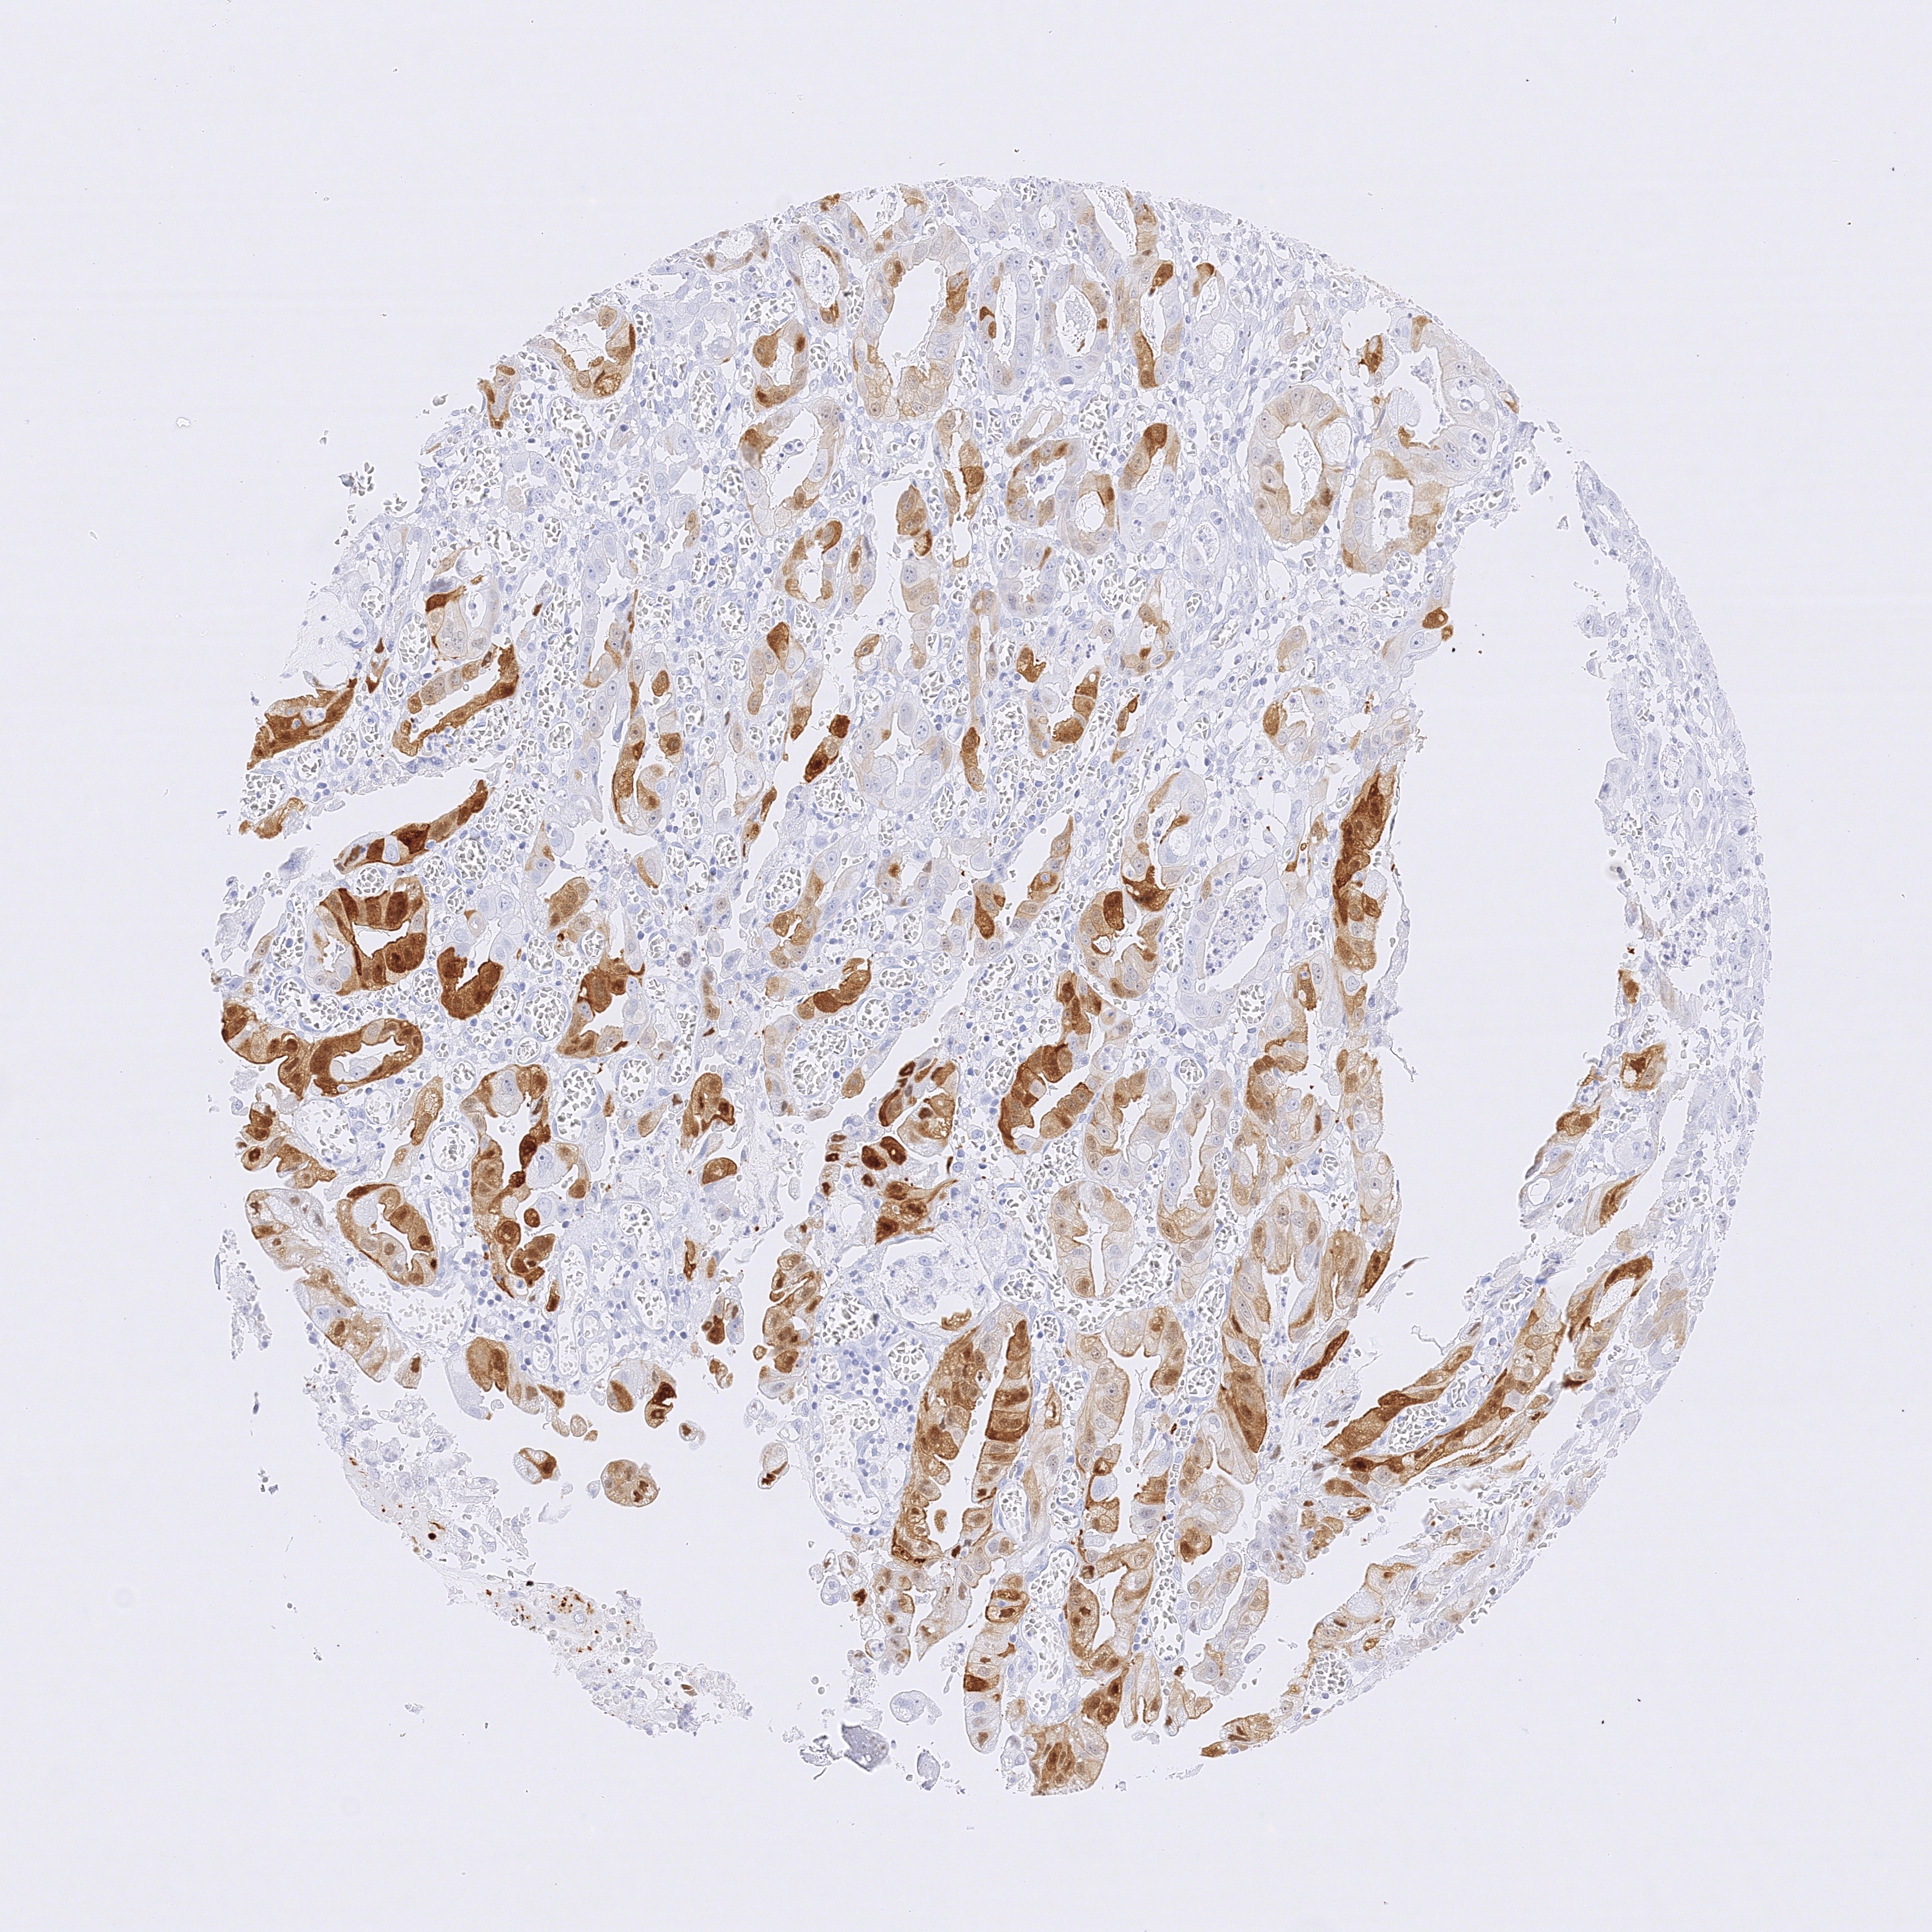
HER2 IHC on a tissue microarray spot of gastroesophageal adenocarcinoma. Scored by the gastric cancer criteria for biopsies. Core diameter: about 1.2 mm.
IHC score: 2+
Interpretation: equivocal
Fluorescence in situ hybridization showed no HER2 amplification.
Final HER2 status: negative.